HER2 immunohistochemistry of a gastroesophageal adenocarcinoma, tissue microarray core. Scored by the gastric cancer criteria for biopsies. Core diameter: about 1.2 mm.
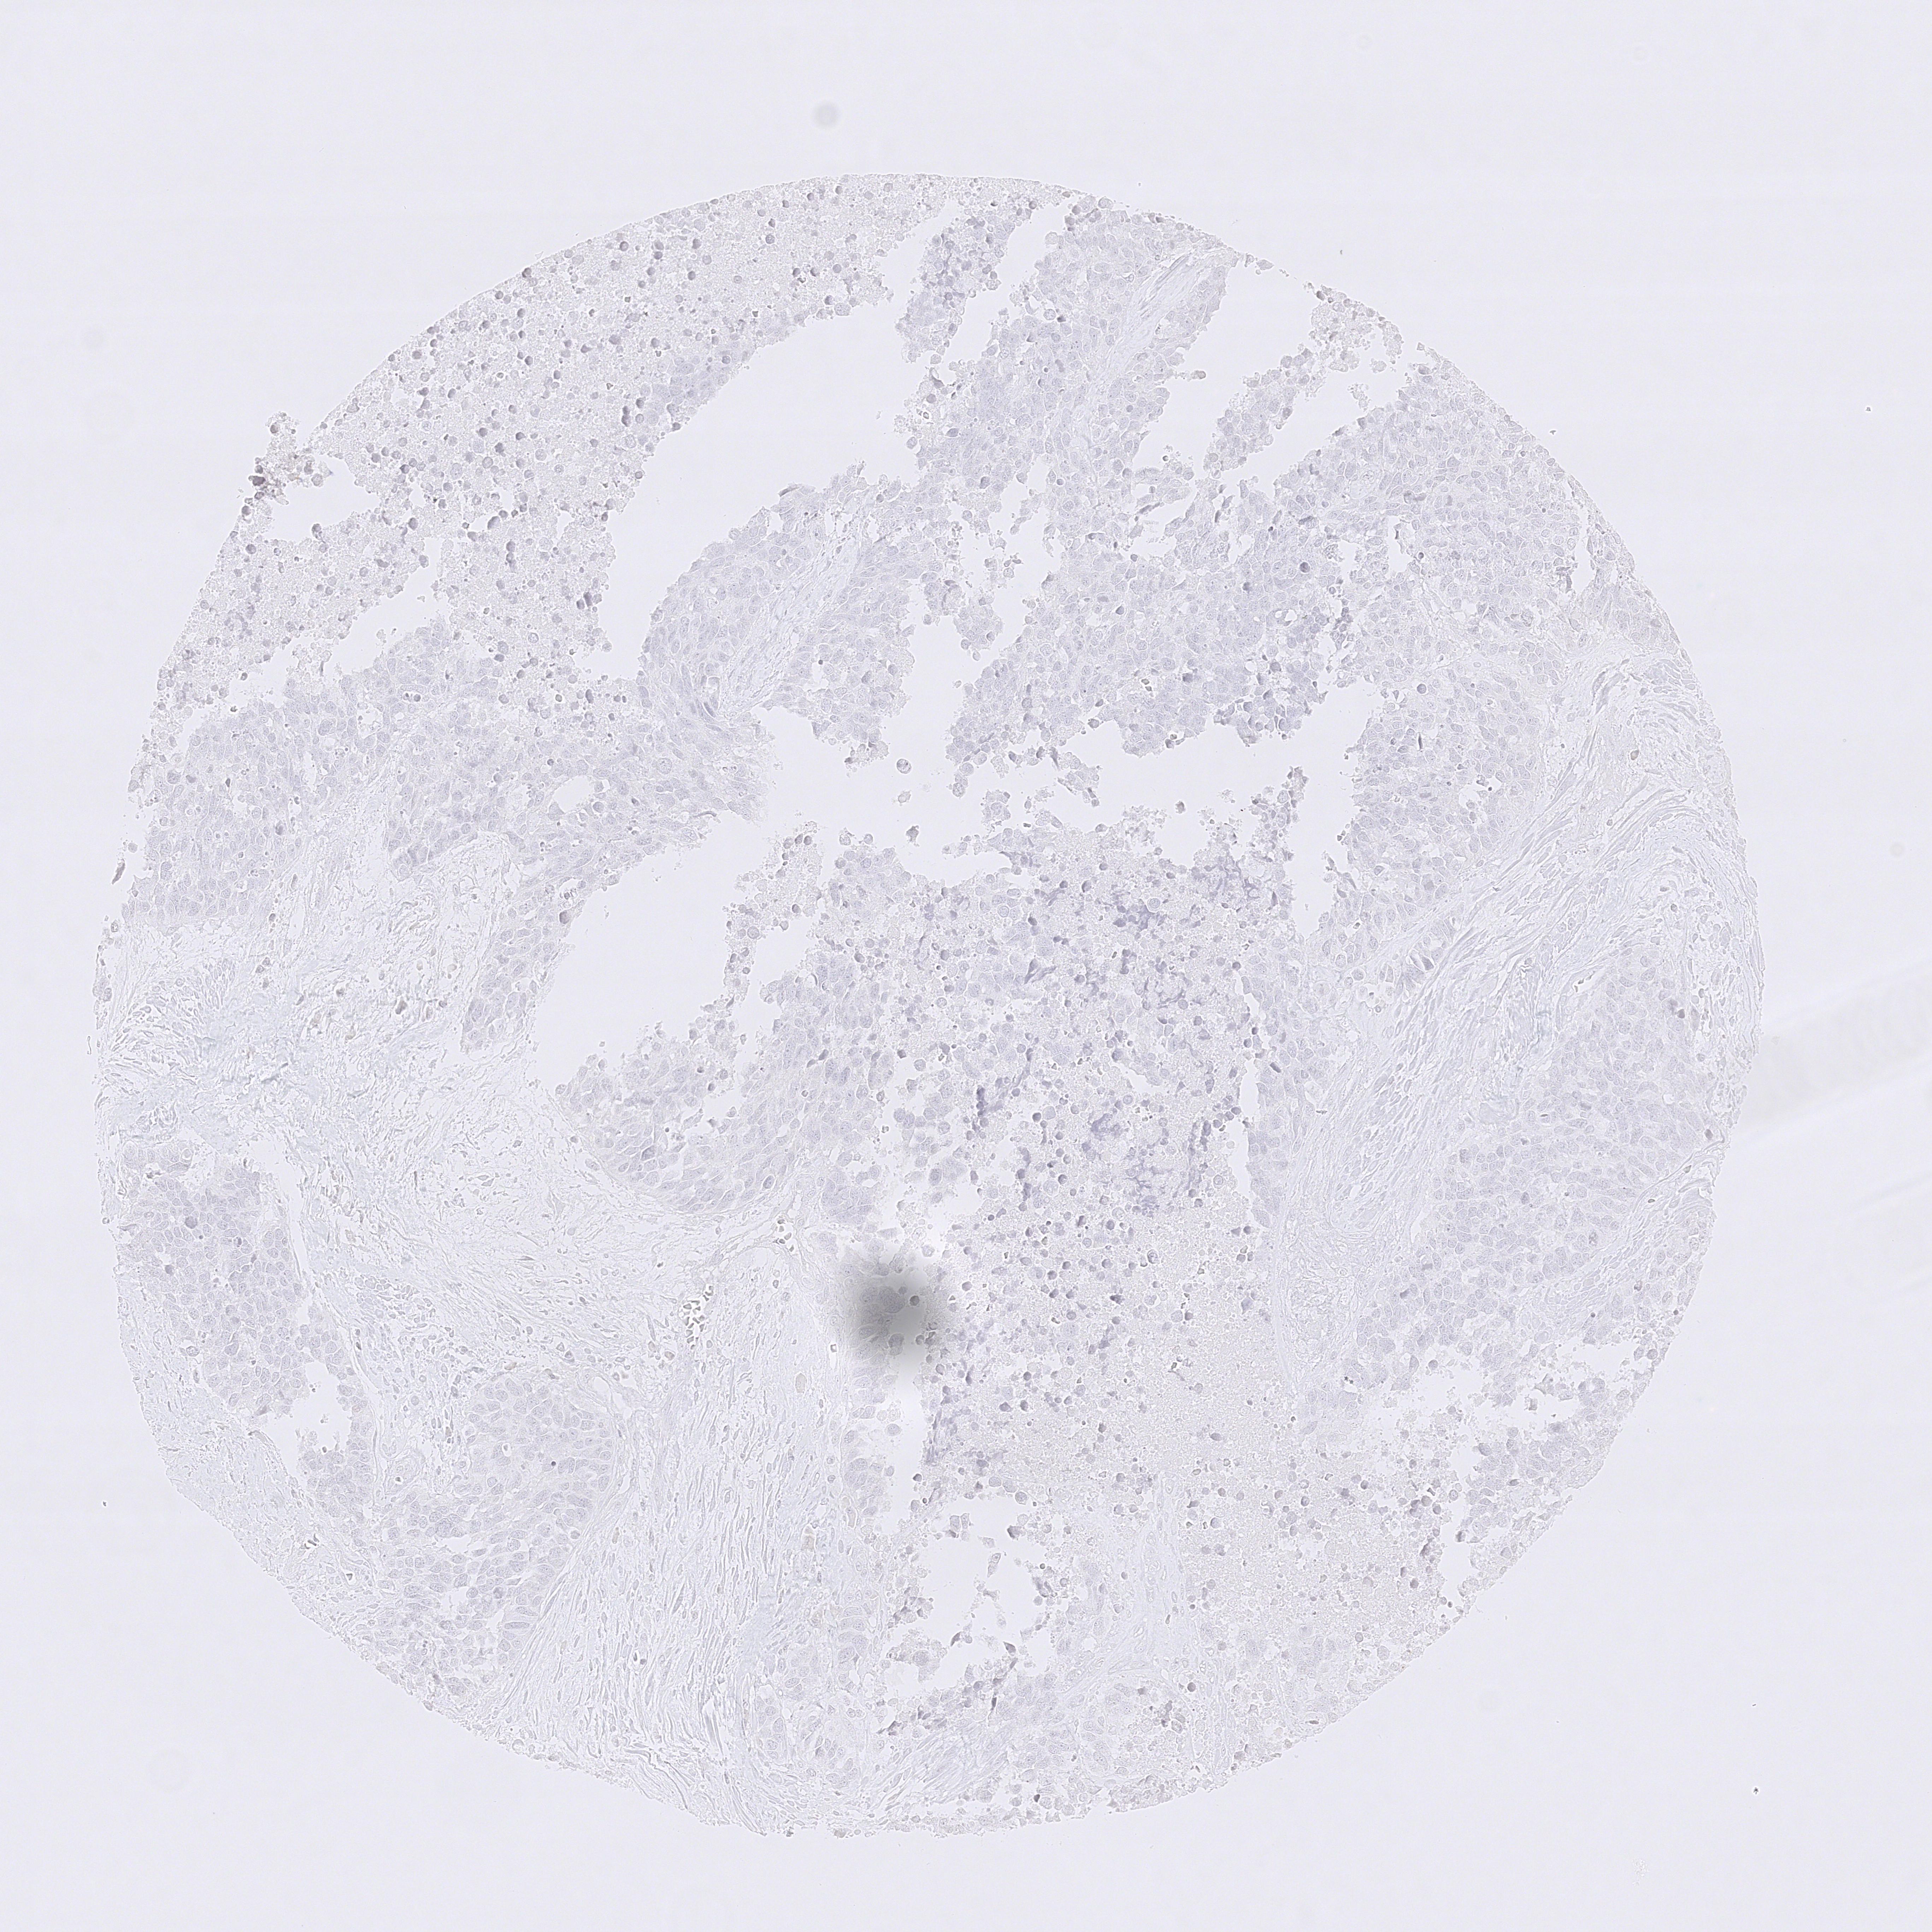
{"her2_ihc_score": "0", "interpretation": "negative"}